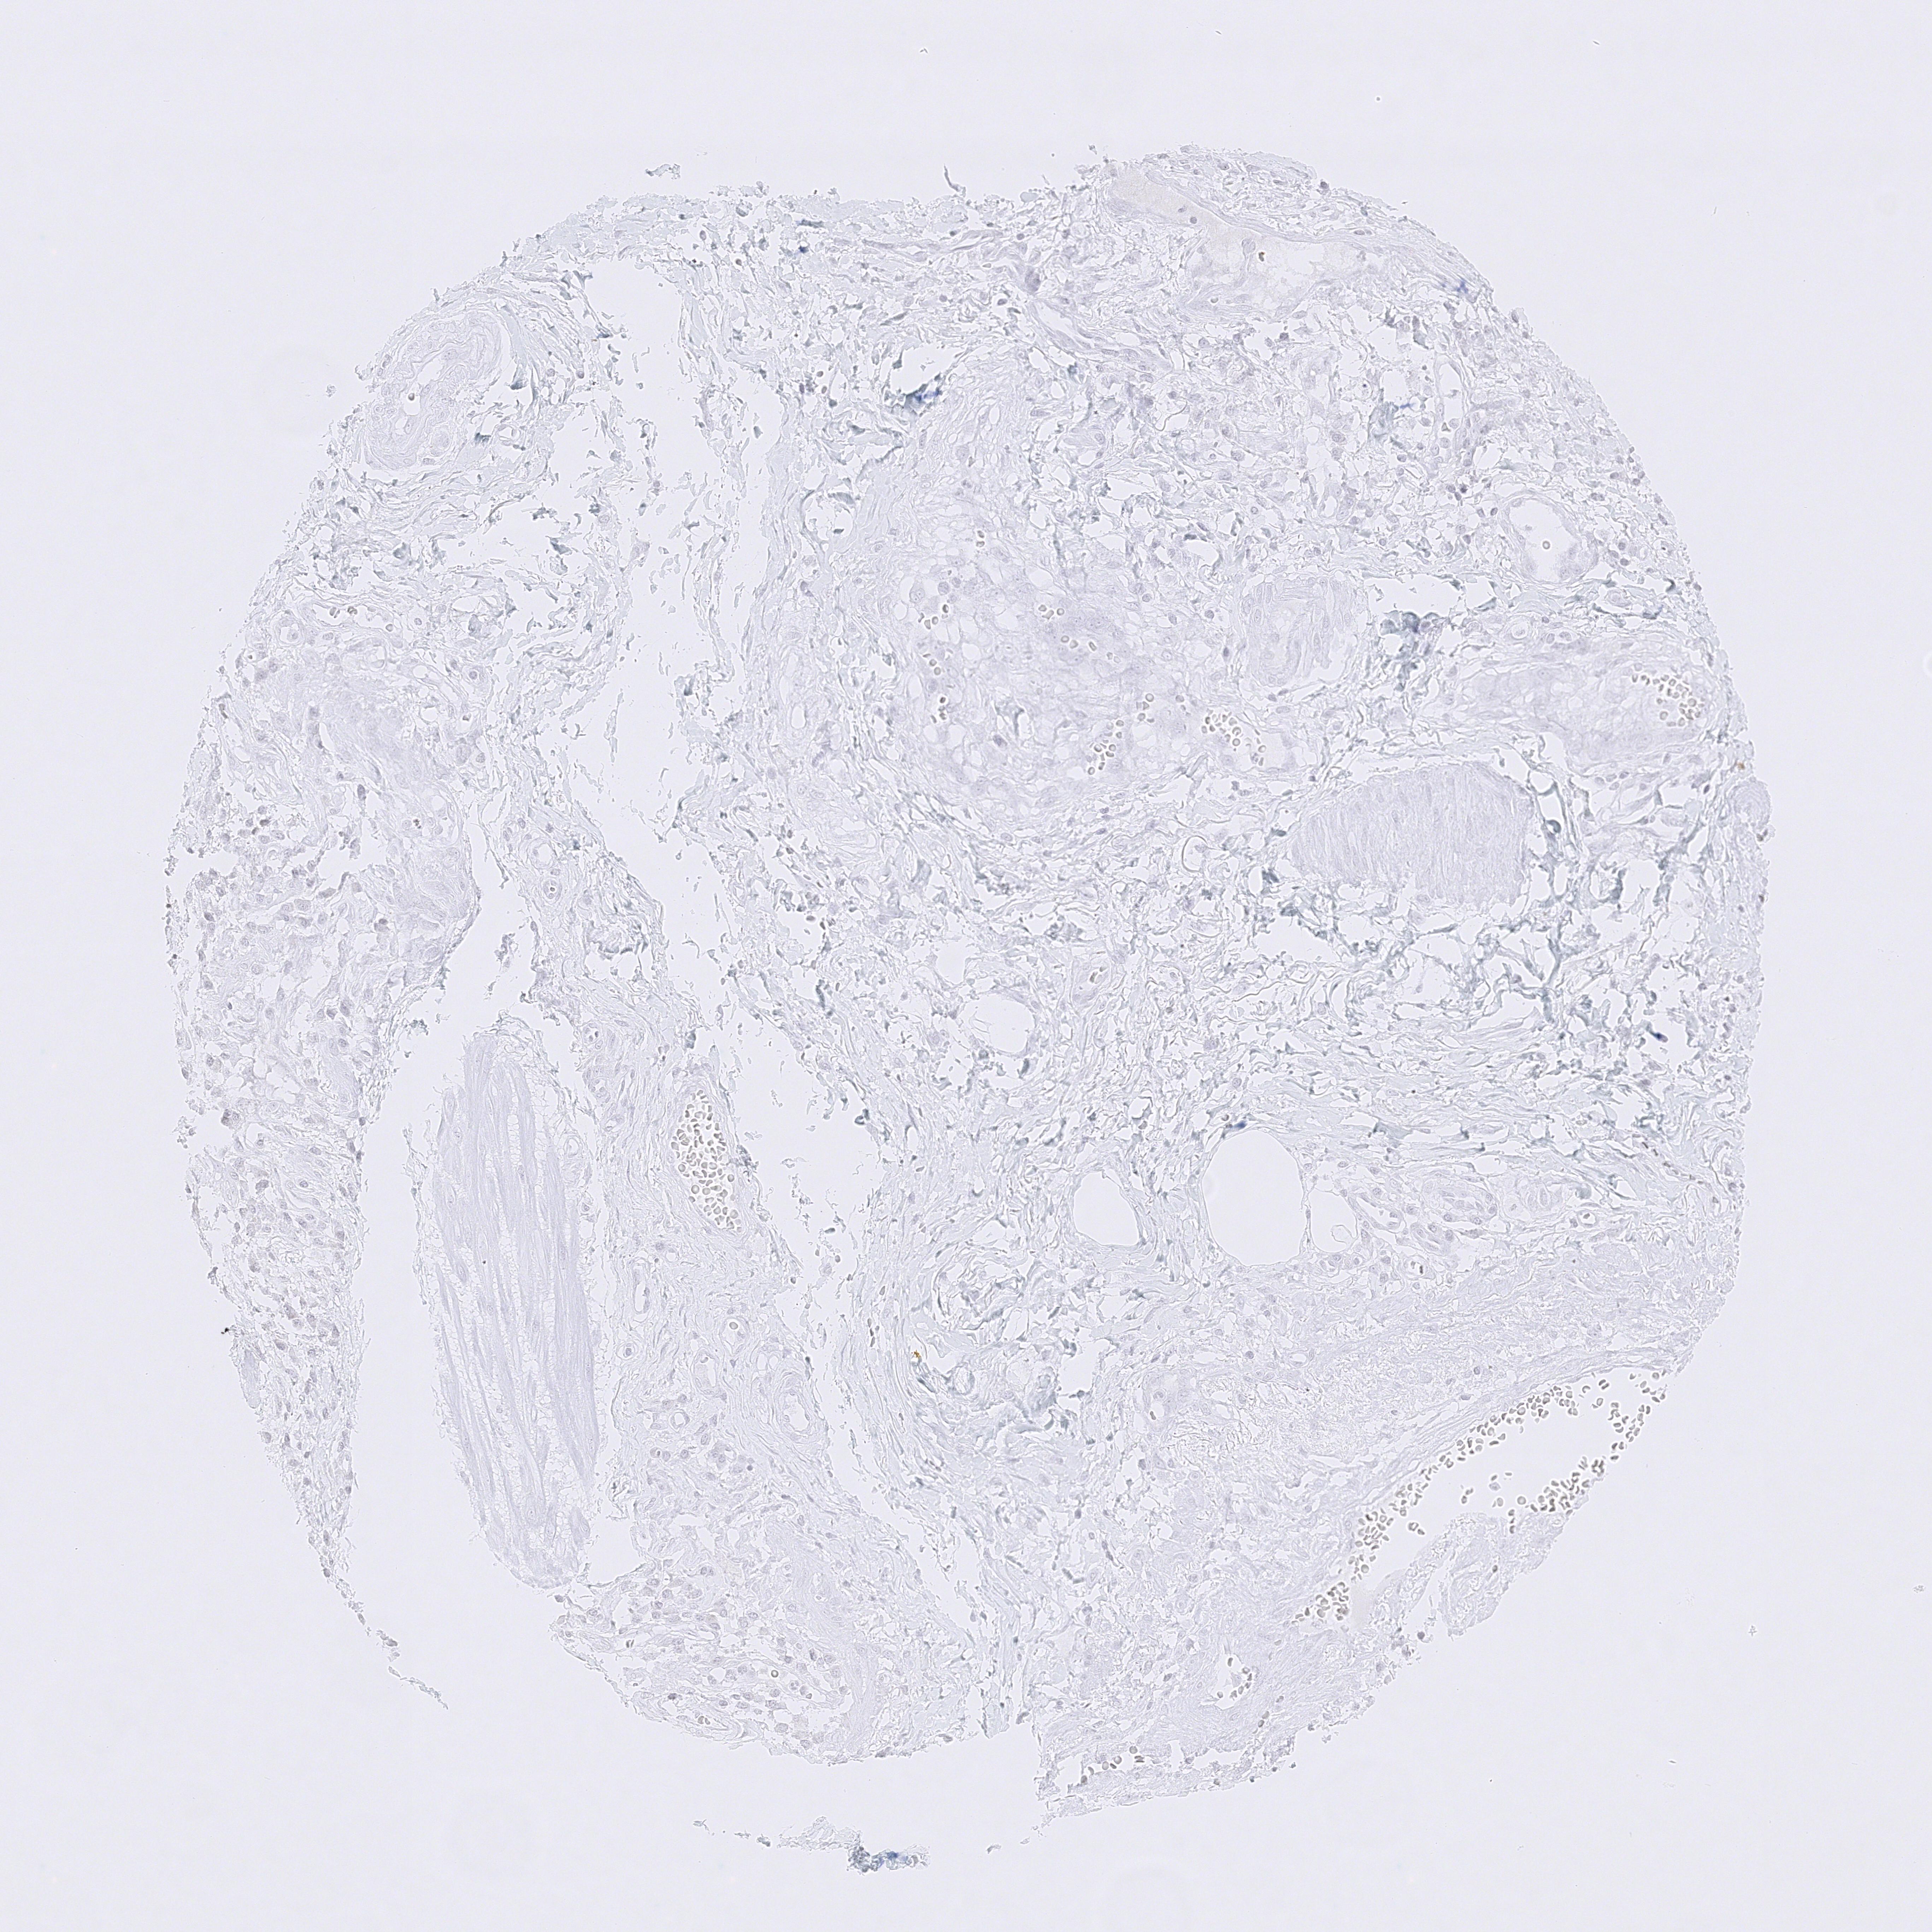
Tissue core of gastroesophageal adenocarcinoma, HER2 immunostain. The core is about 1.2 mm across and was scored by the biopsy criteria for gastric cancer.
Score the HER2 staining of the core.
HER2 score 0, defined as no membrane staining, or staining in fewer than 5 tumor cells. The result is negative.